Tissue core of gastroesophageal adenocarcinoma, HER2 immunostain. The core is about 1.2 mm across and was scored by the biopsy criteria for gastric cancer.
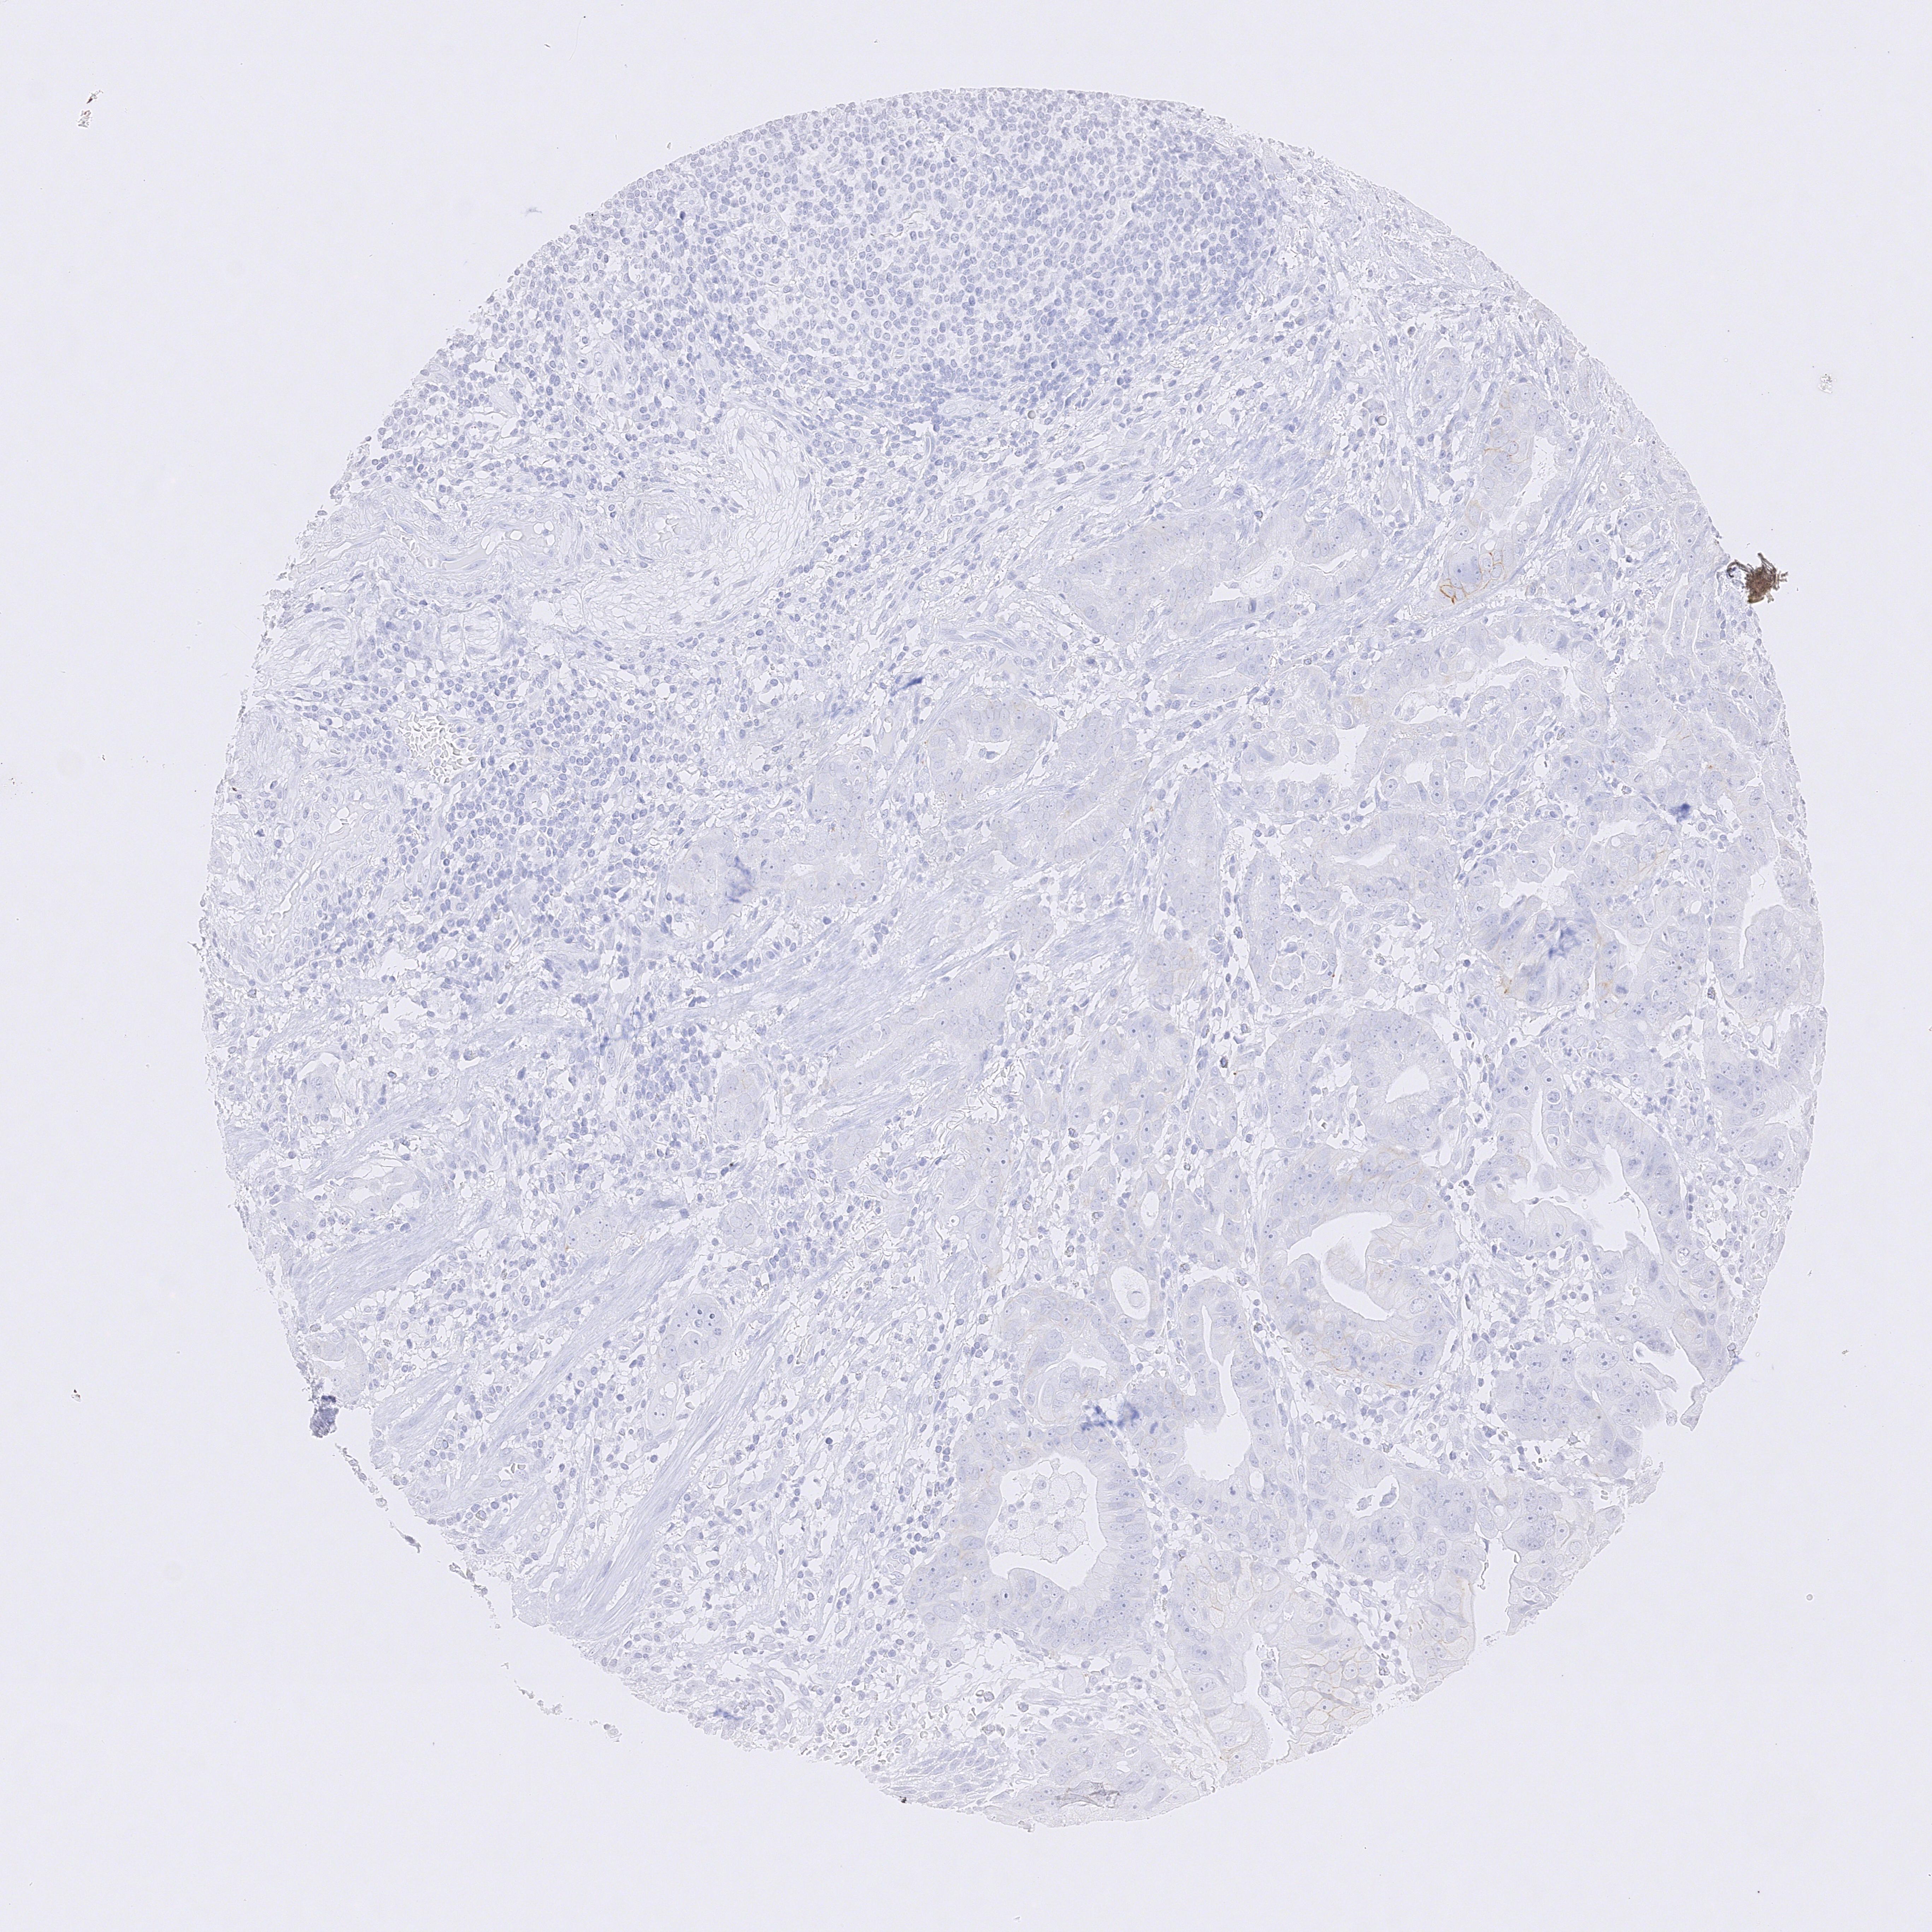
Score 0, which is negative.